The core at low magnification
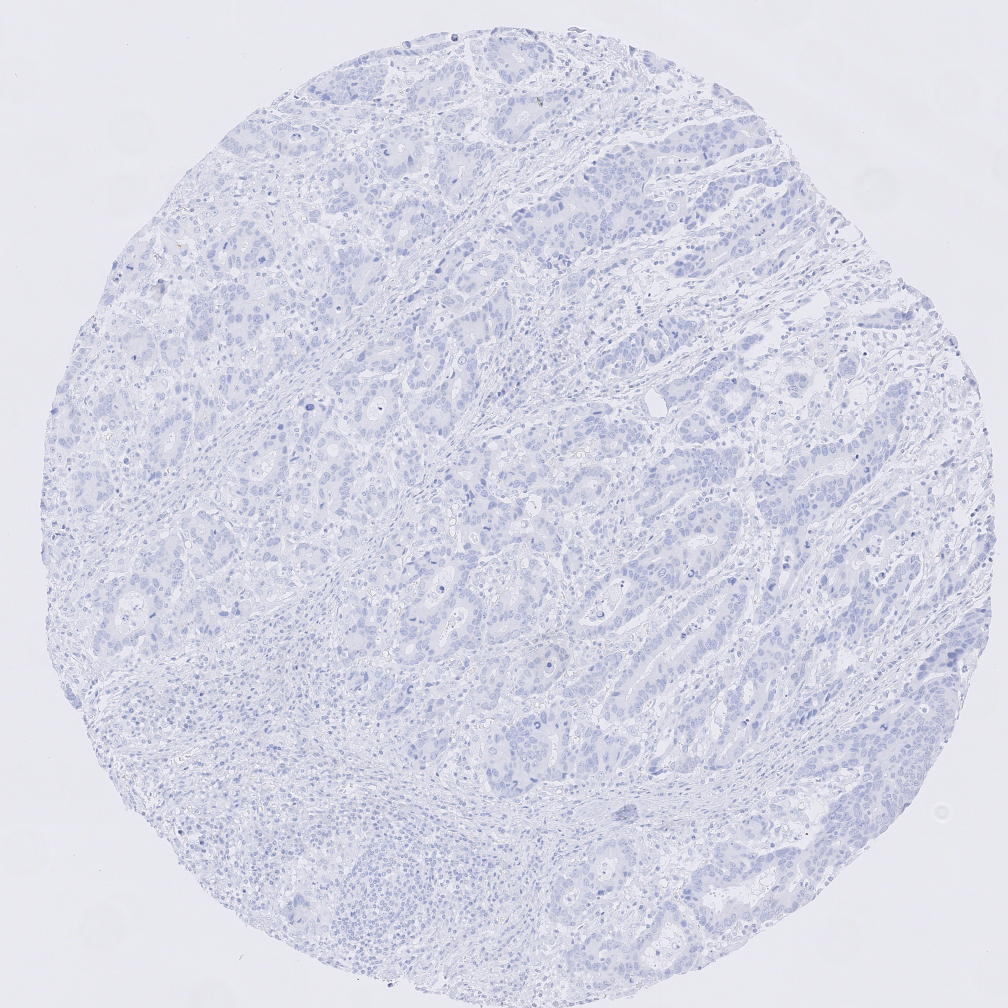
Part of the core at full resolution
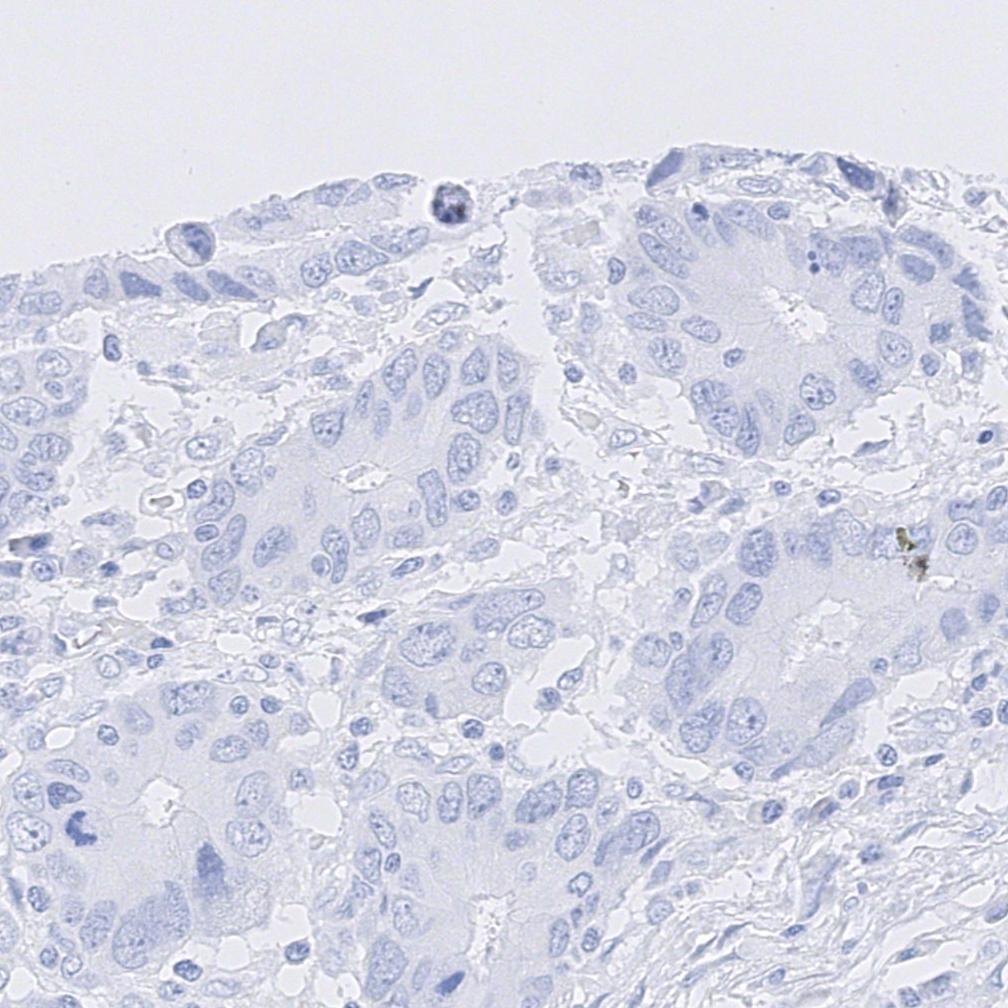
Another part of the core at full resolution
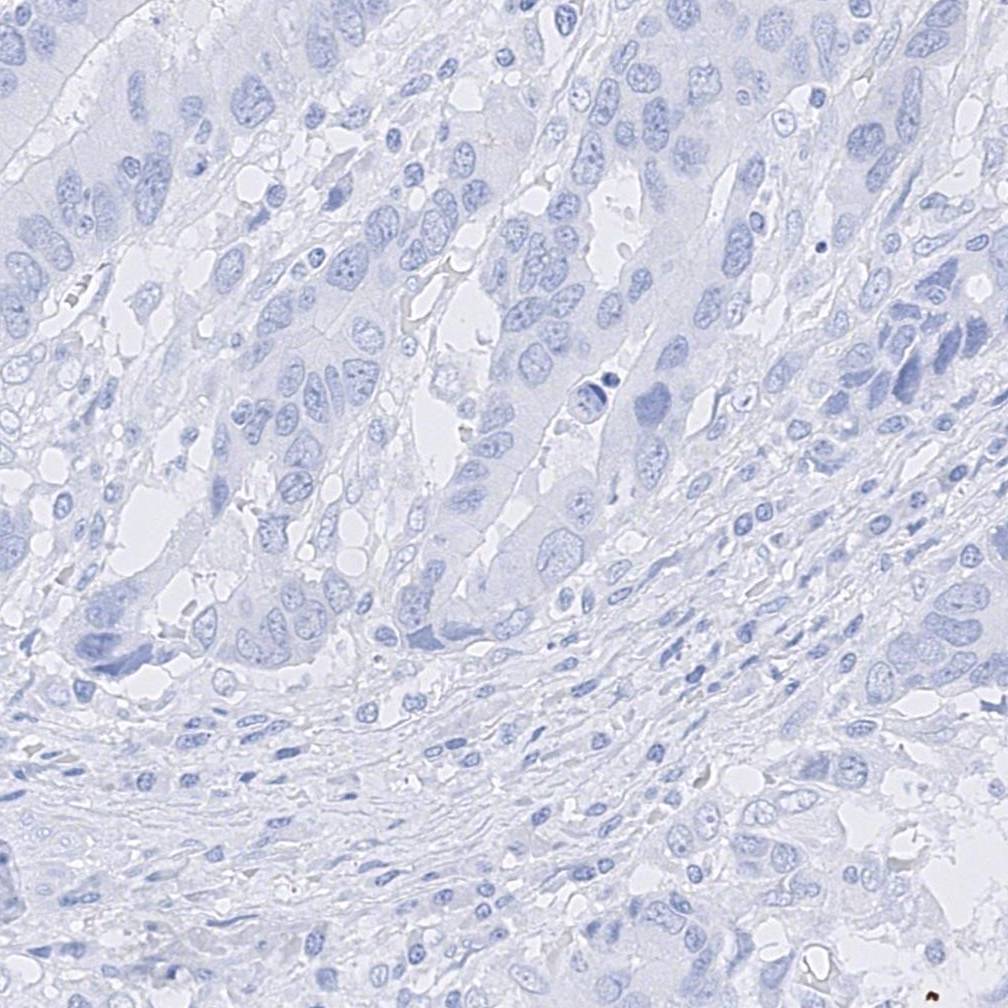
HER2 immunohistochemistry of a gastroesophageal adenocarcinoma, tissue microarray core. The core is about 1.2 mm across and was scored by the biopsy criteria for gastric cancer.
HER2 status: negative